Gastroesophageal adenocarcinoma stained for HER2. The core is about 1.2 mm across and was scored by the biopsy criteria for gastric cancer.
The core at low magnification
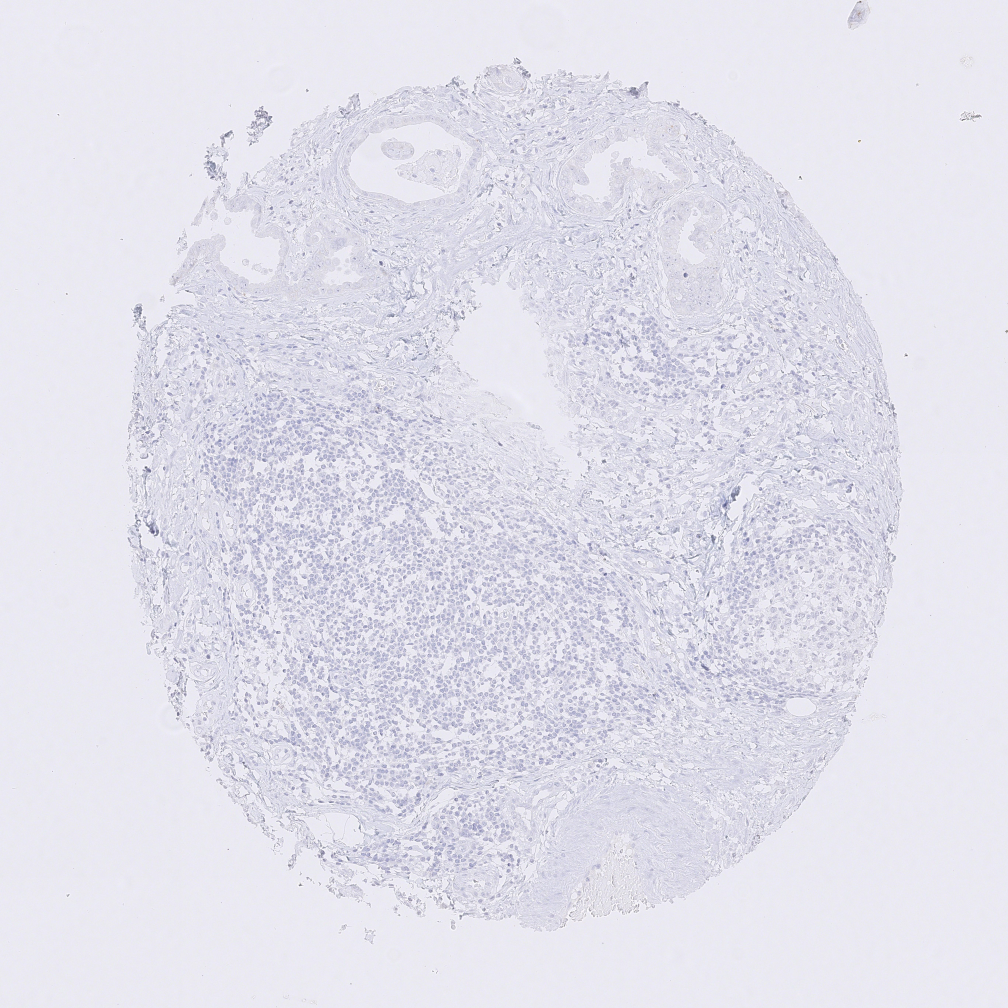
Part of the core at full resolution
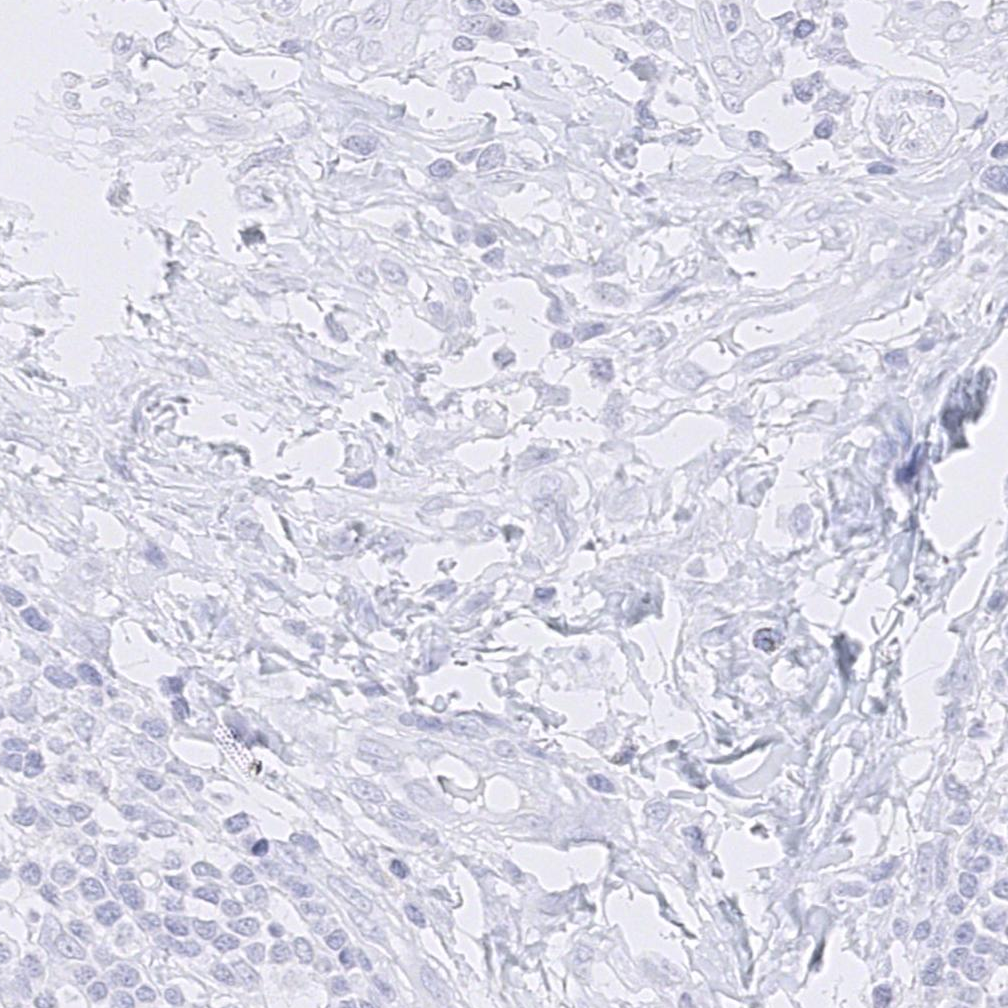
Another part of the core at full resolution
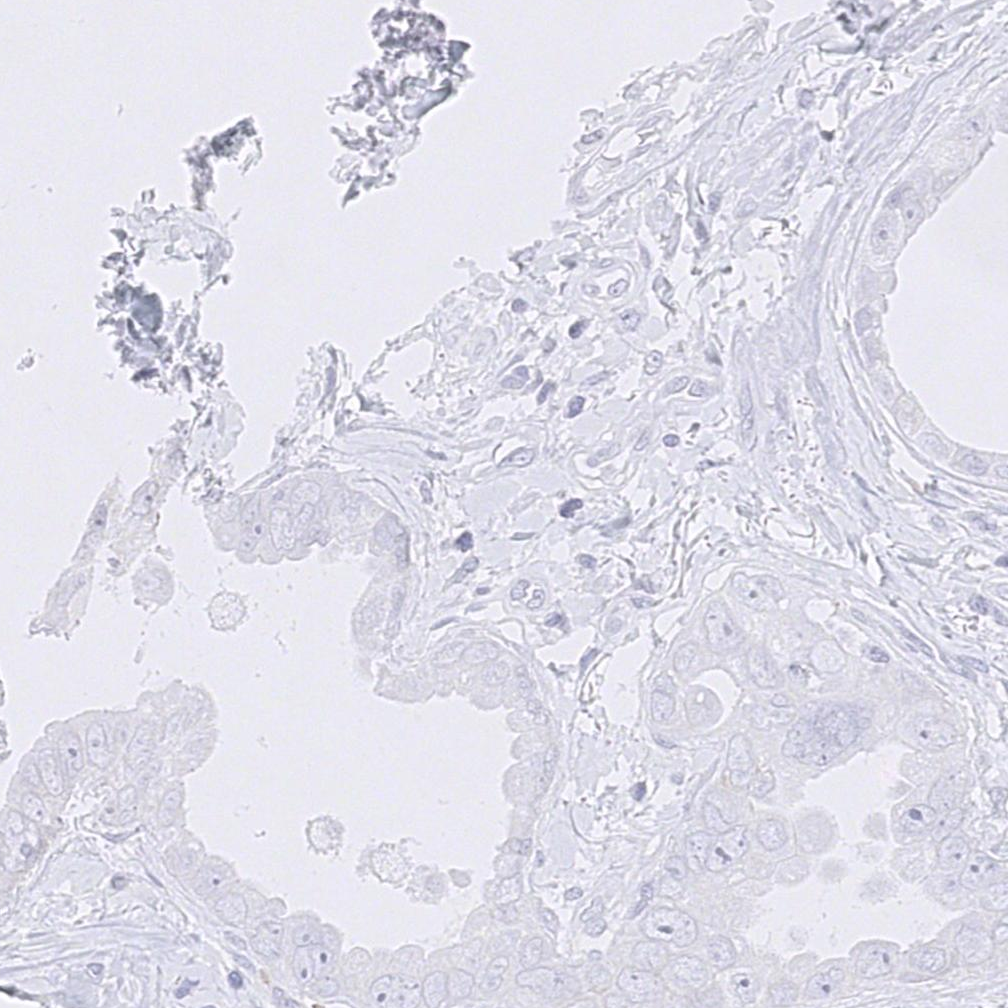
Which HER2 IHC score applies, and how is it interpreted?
HER2 IHC score: 0, negative. This score means no membrane staining, or staining in fewer than 5 tumor cells.